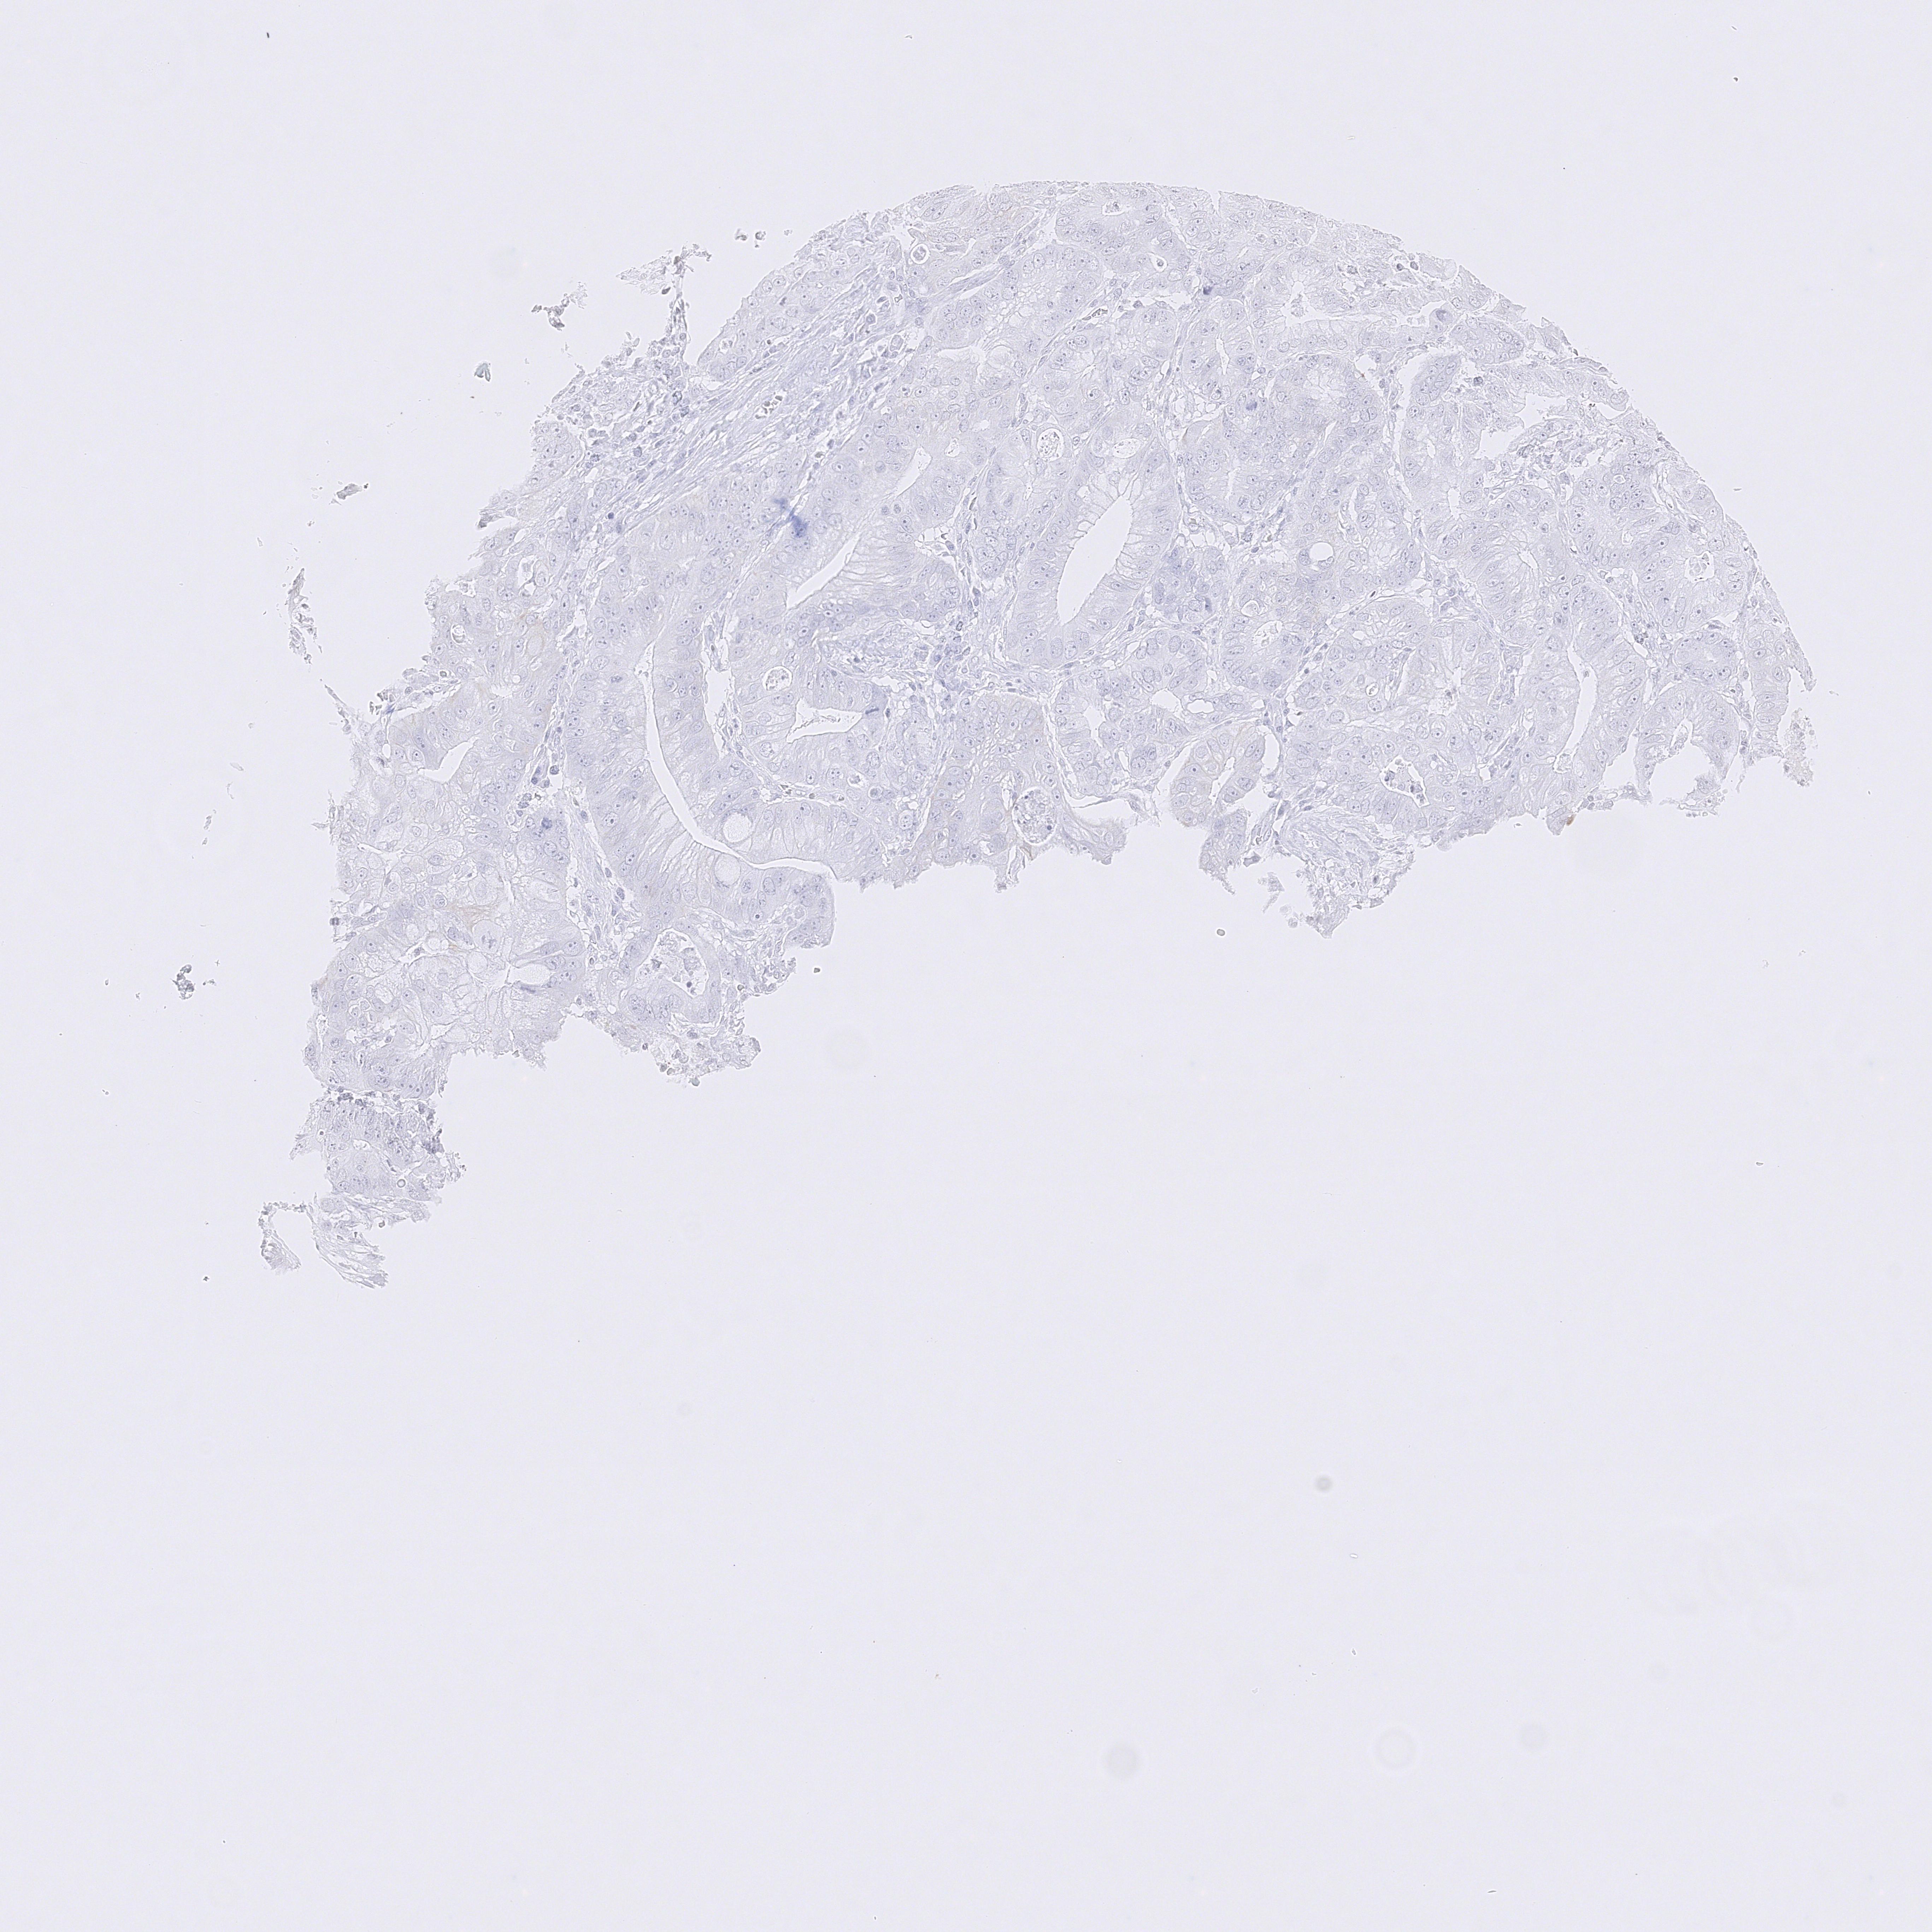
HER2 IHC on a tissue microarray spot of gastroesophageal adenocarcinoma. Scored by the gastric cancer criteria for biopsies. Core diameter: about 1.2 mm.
HER2 IHC score: 0
Interpretation: negative